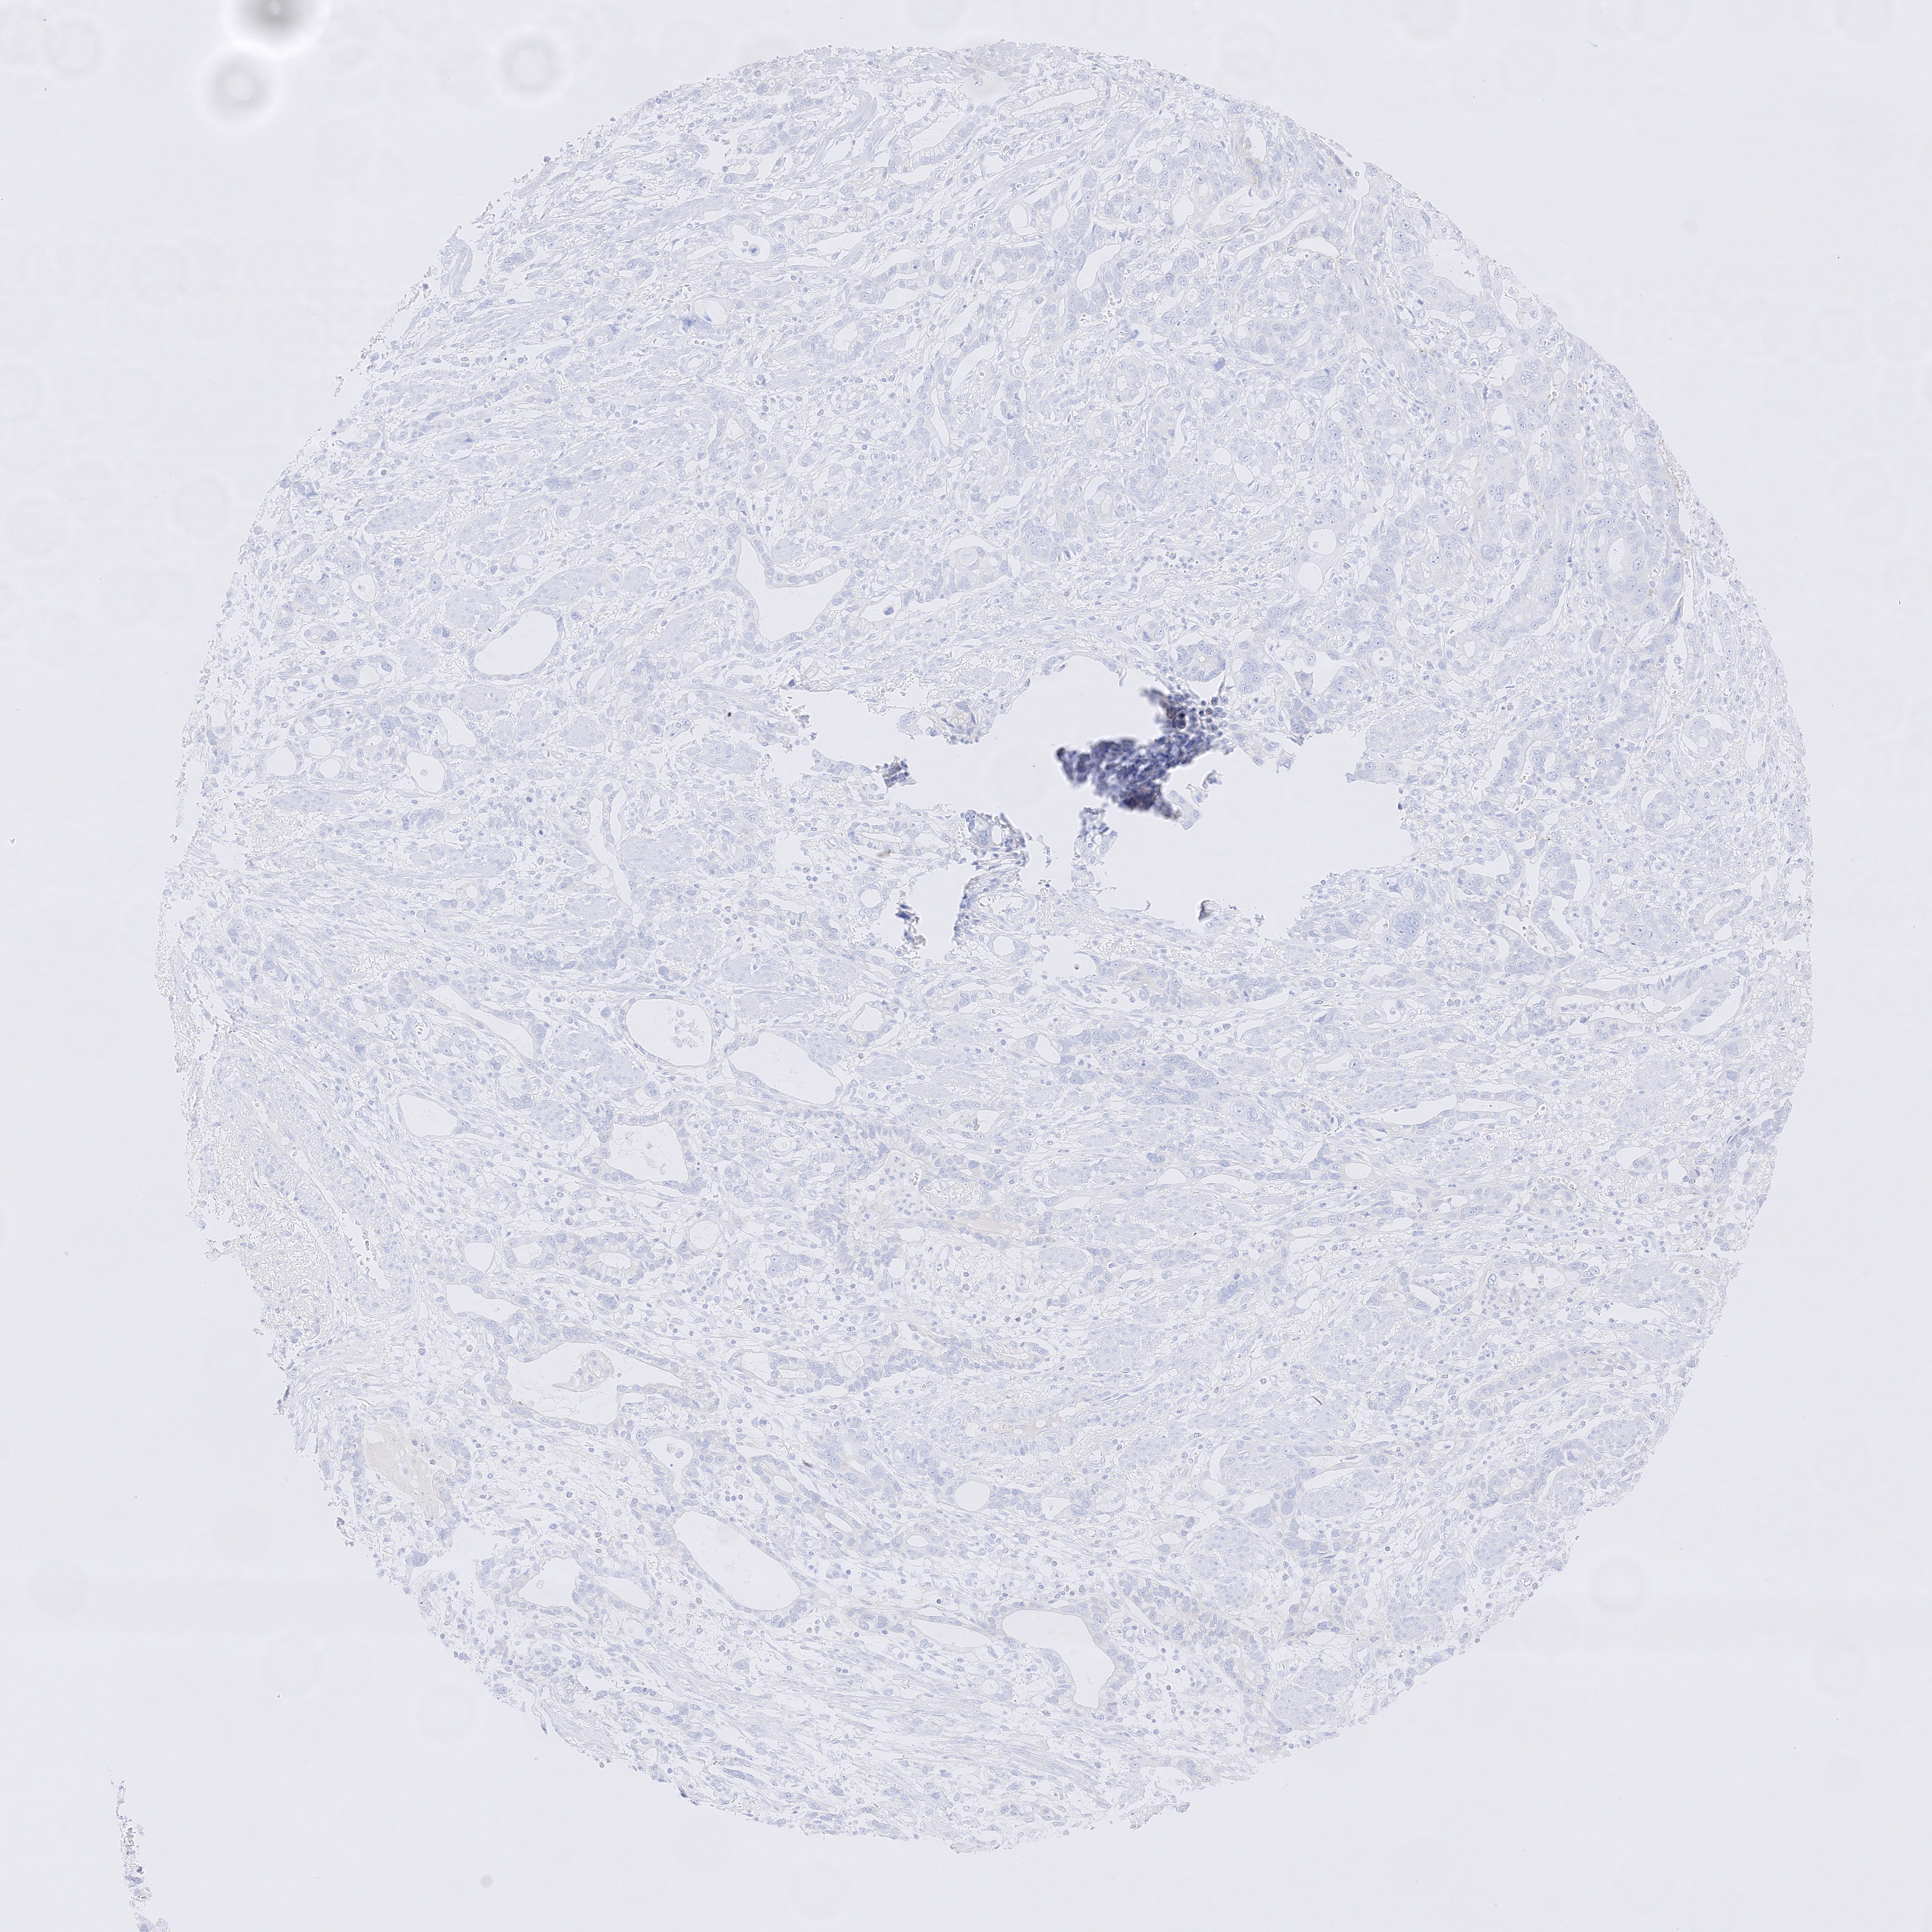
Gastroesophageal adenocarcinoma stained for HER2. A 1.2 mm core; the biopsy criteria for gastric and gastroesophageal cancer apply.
HER2 status: negative.